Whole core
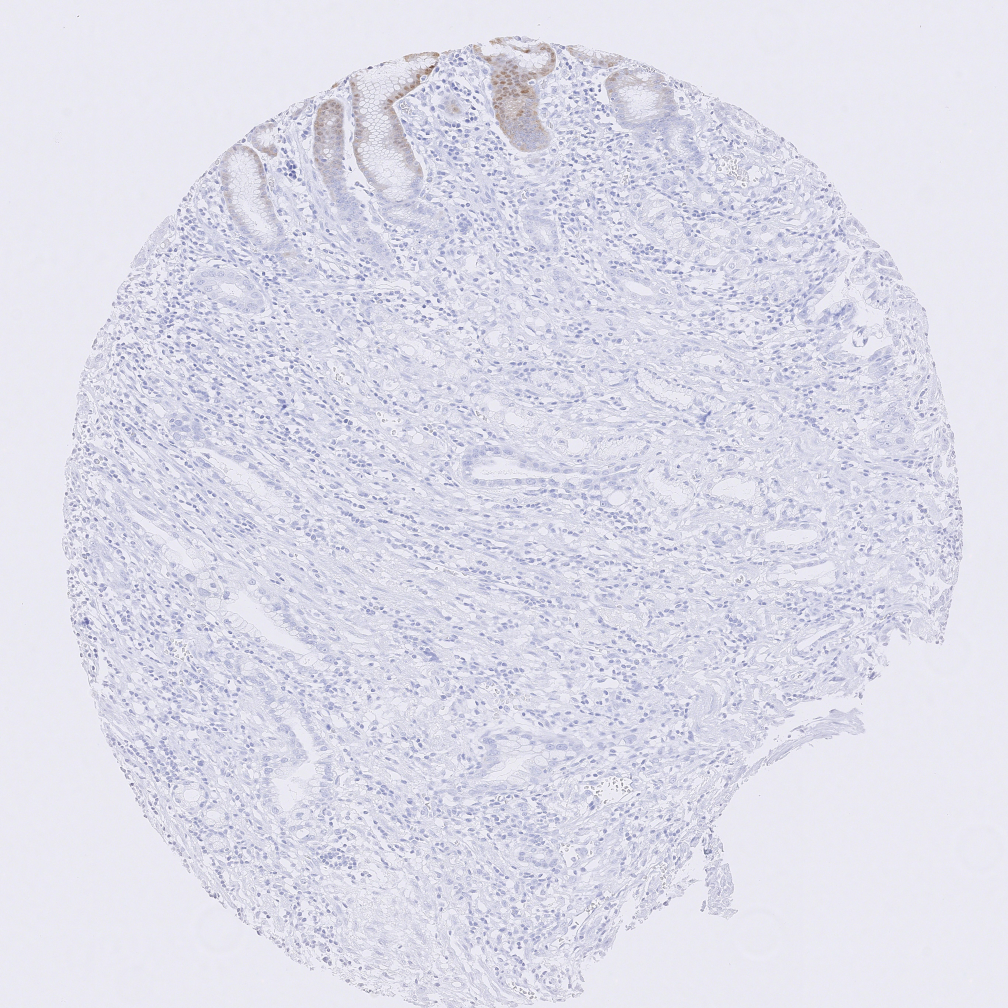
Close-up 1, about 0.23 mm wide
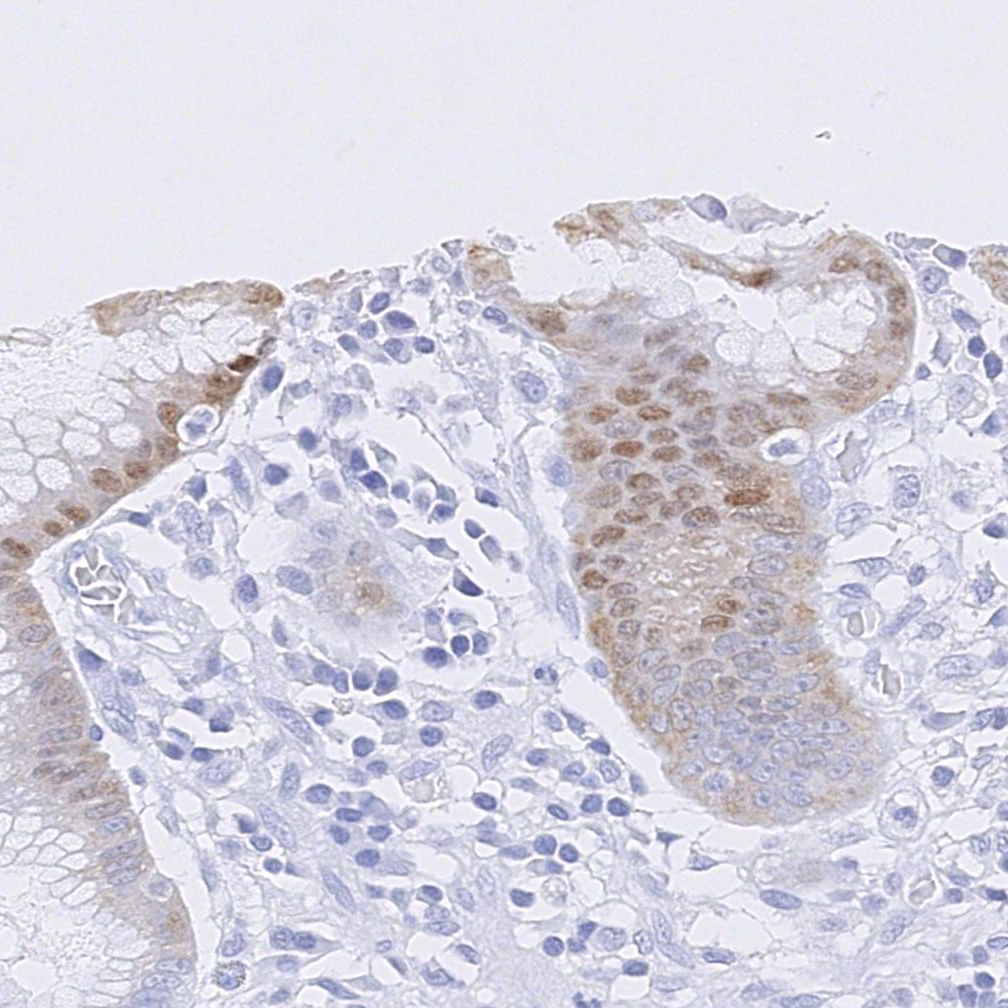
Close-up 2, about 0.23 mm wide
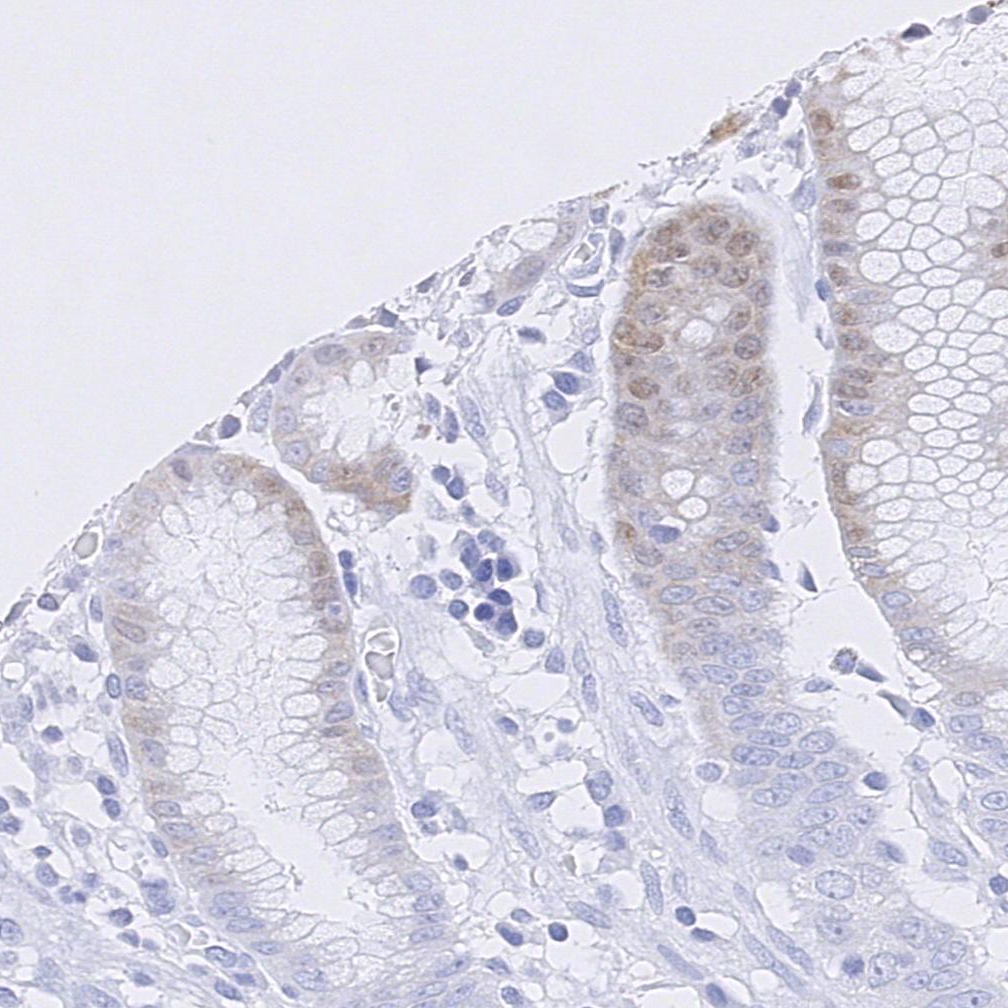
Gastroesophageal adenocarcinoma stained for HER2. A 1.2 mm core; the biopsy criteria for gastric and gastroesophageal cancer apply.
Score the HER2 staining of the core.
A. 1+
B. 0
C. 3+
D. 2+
B. 0